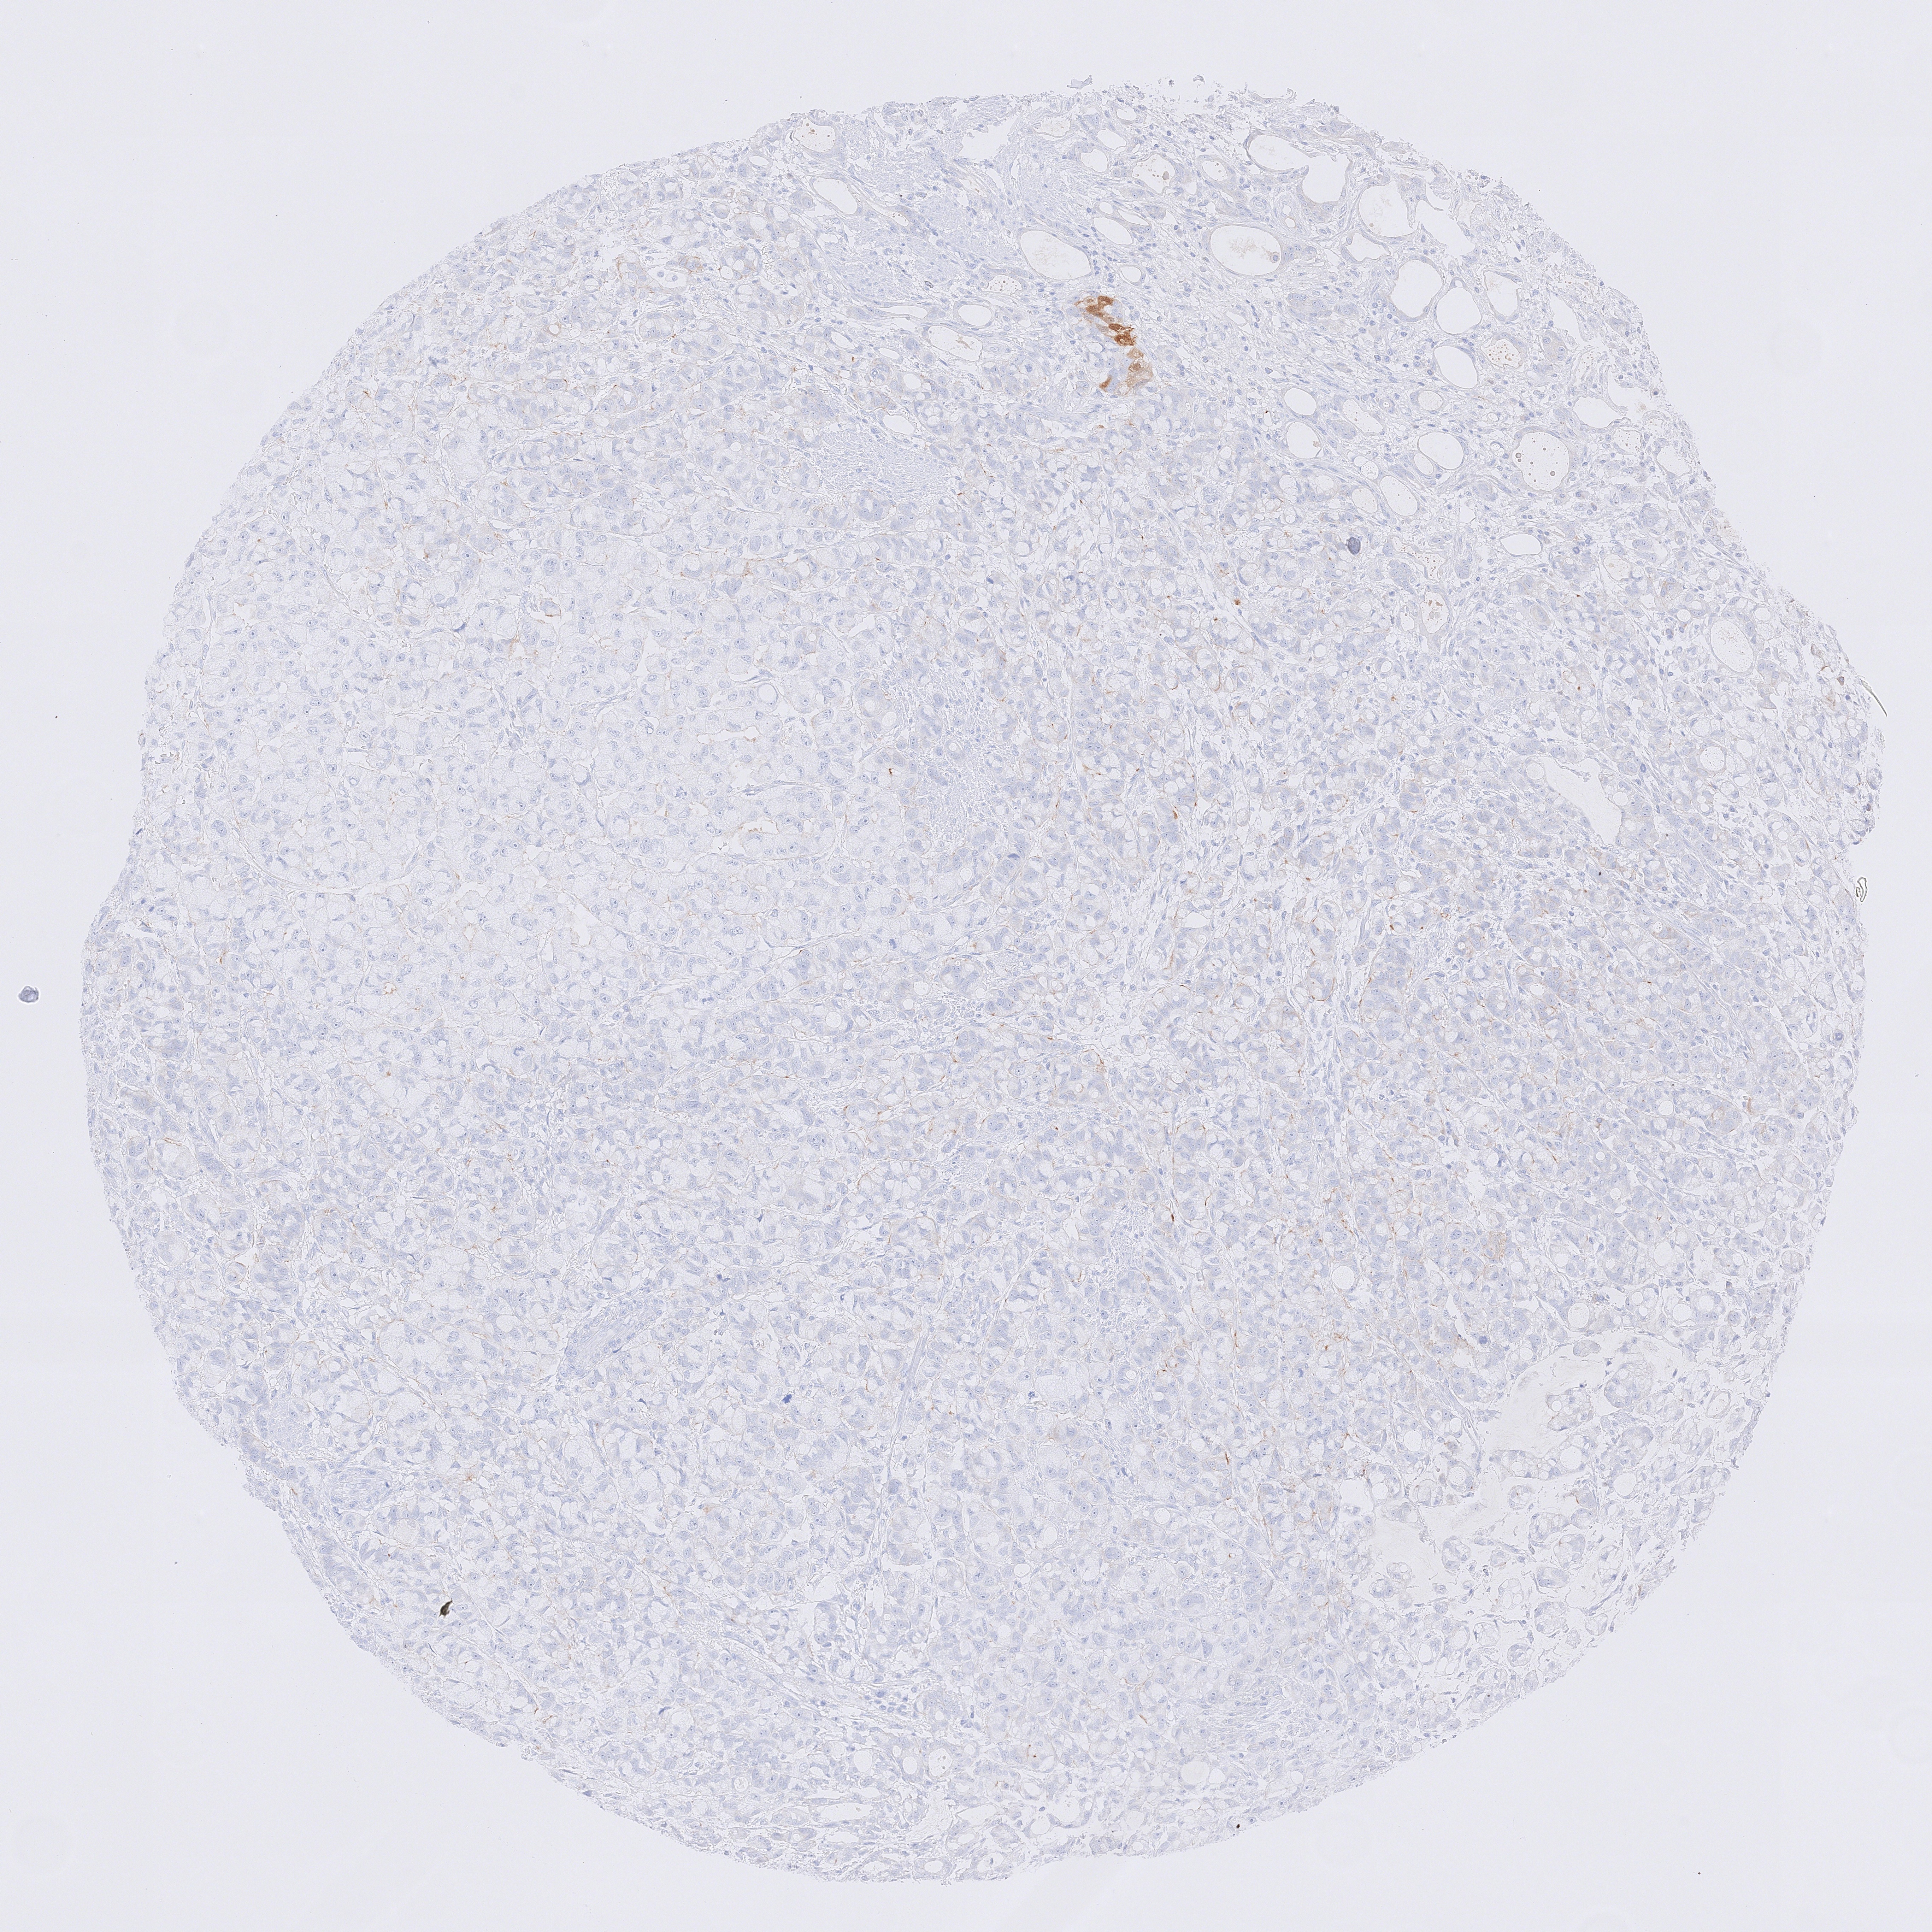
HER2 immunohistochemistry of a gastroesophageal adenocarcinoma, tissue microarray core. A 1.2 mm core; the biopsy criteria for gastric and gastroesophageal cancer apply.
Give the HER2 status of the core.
The core is HER2-negative.